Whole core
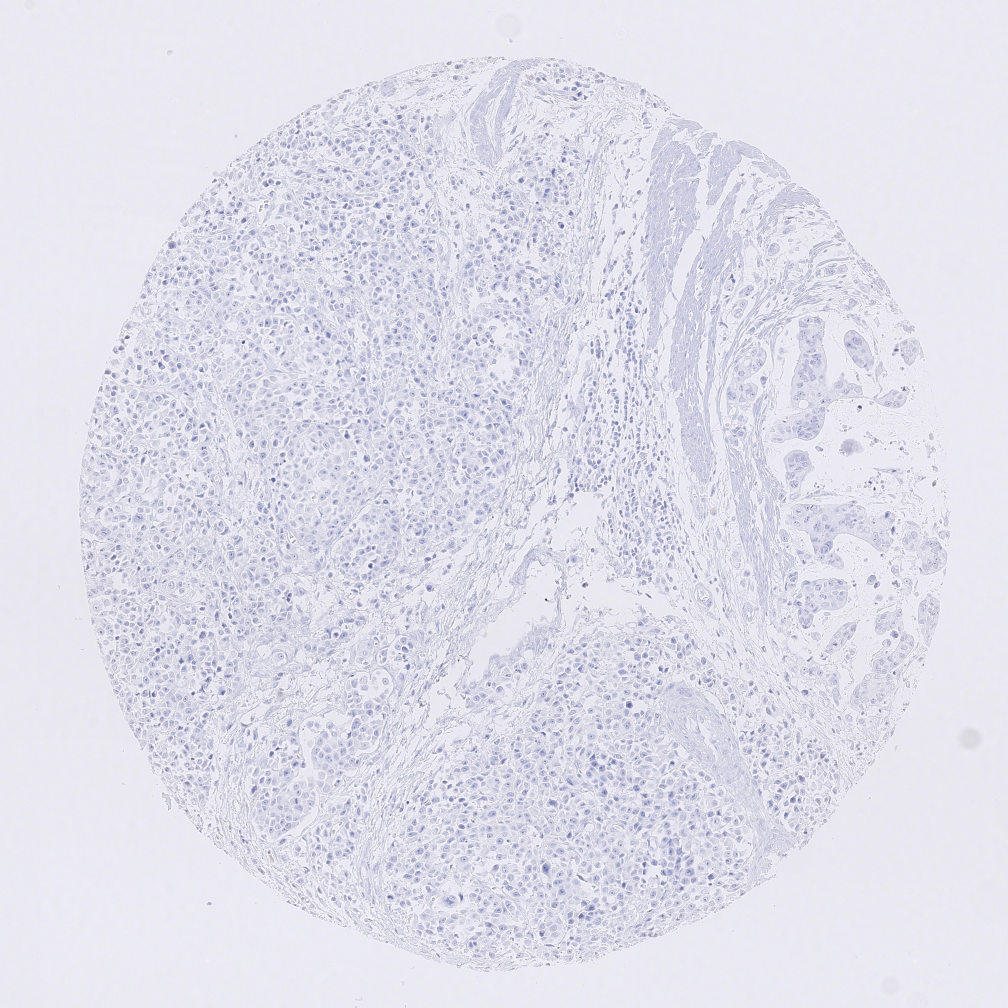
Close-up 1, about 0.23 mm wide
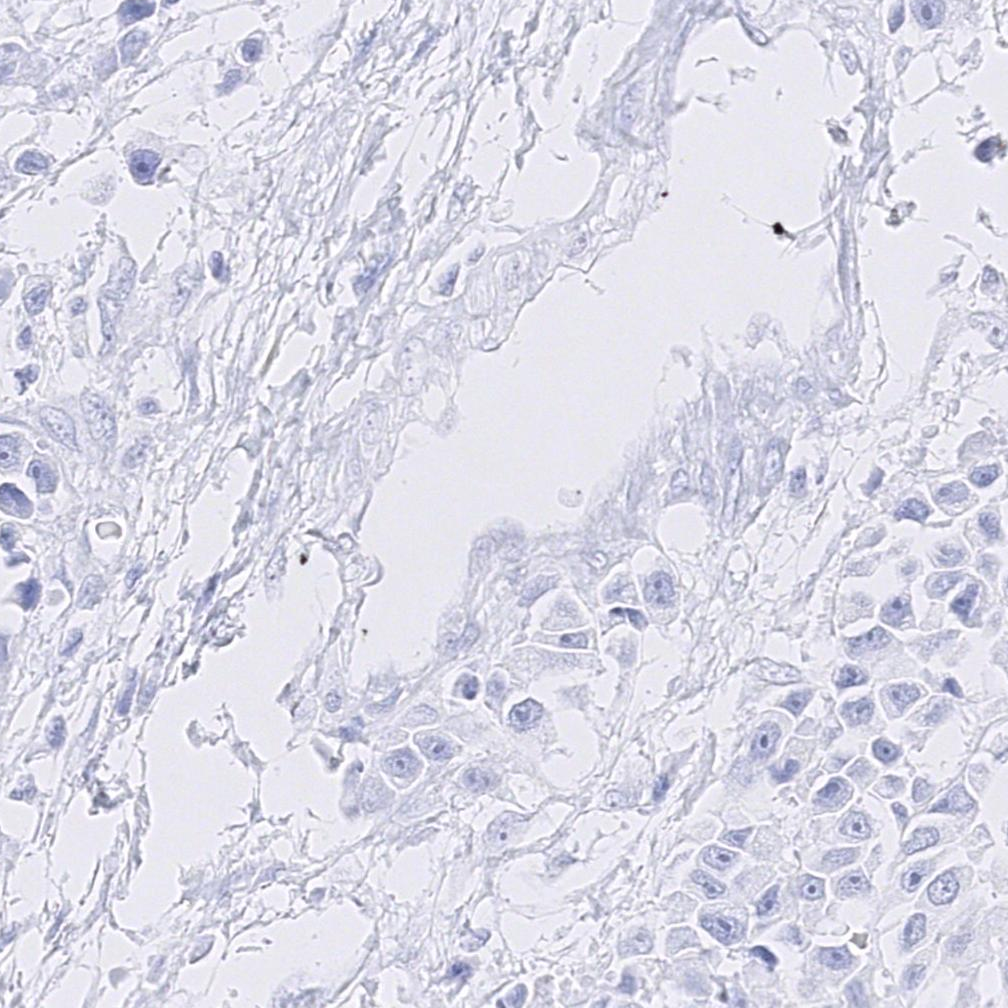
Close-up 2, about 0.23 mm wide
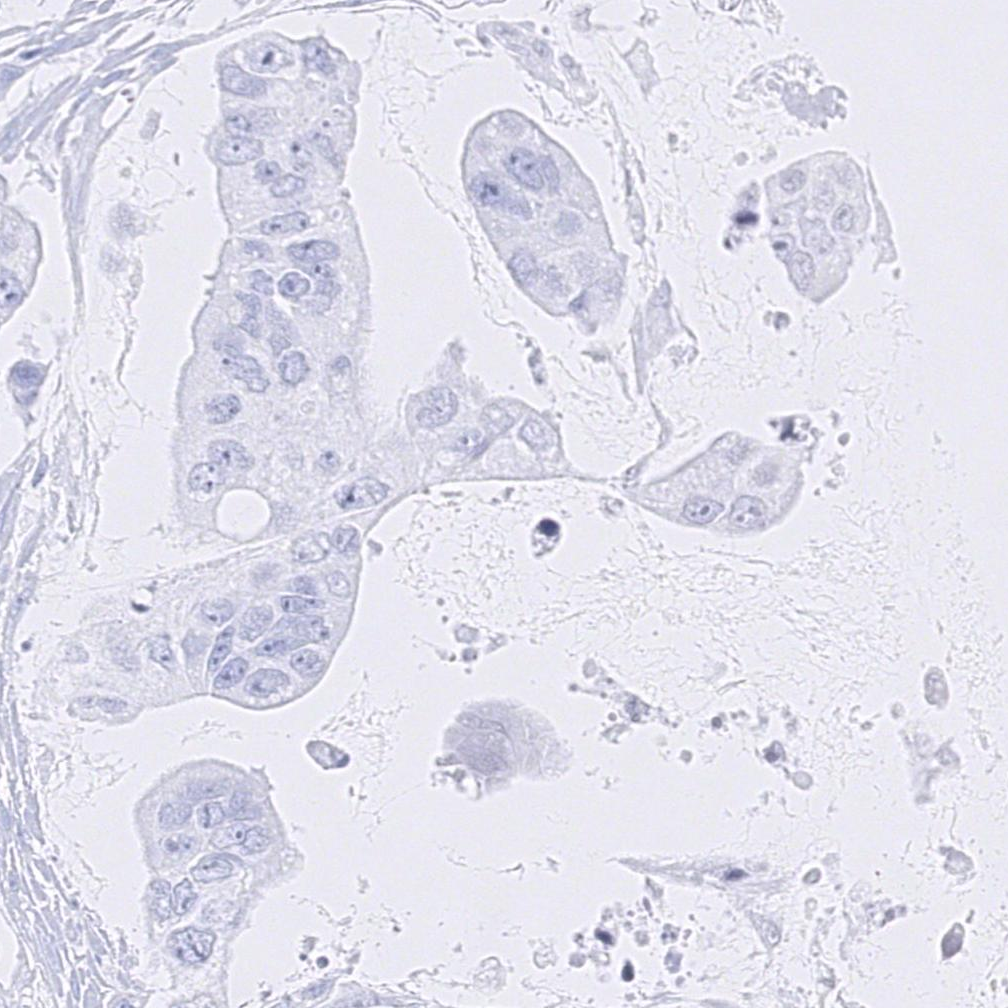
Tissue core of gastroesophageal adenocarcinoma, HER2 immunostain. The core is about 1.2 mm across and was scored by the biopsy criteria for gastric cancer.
{"her2_score": "0", "interpretation": "negative"}